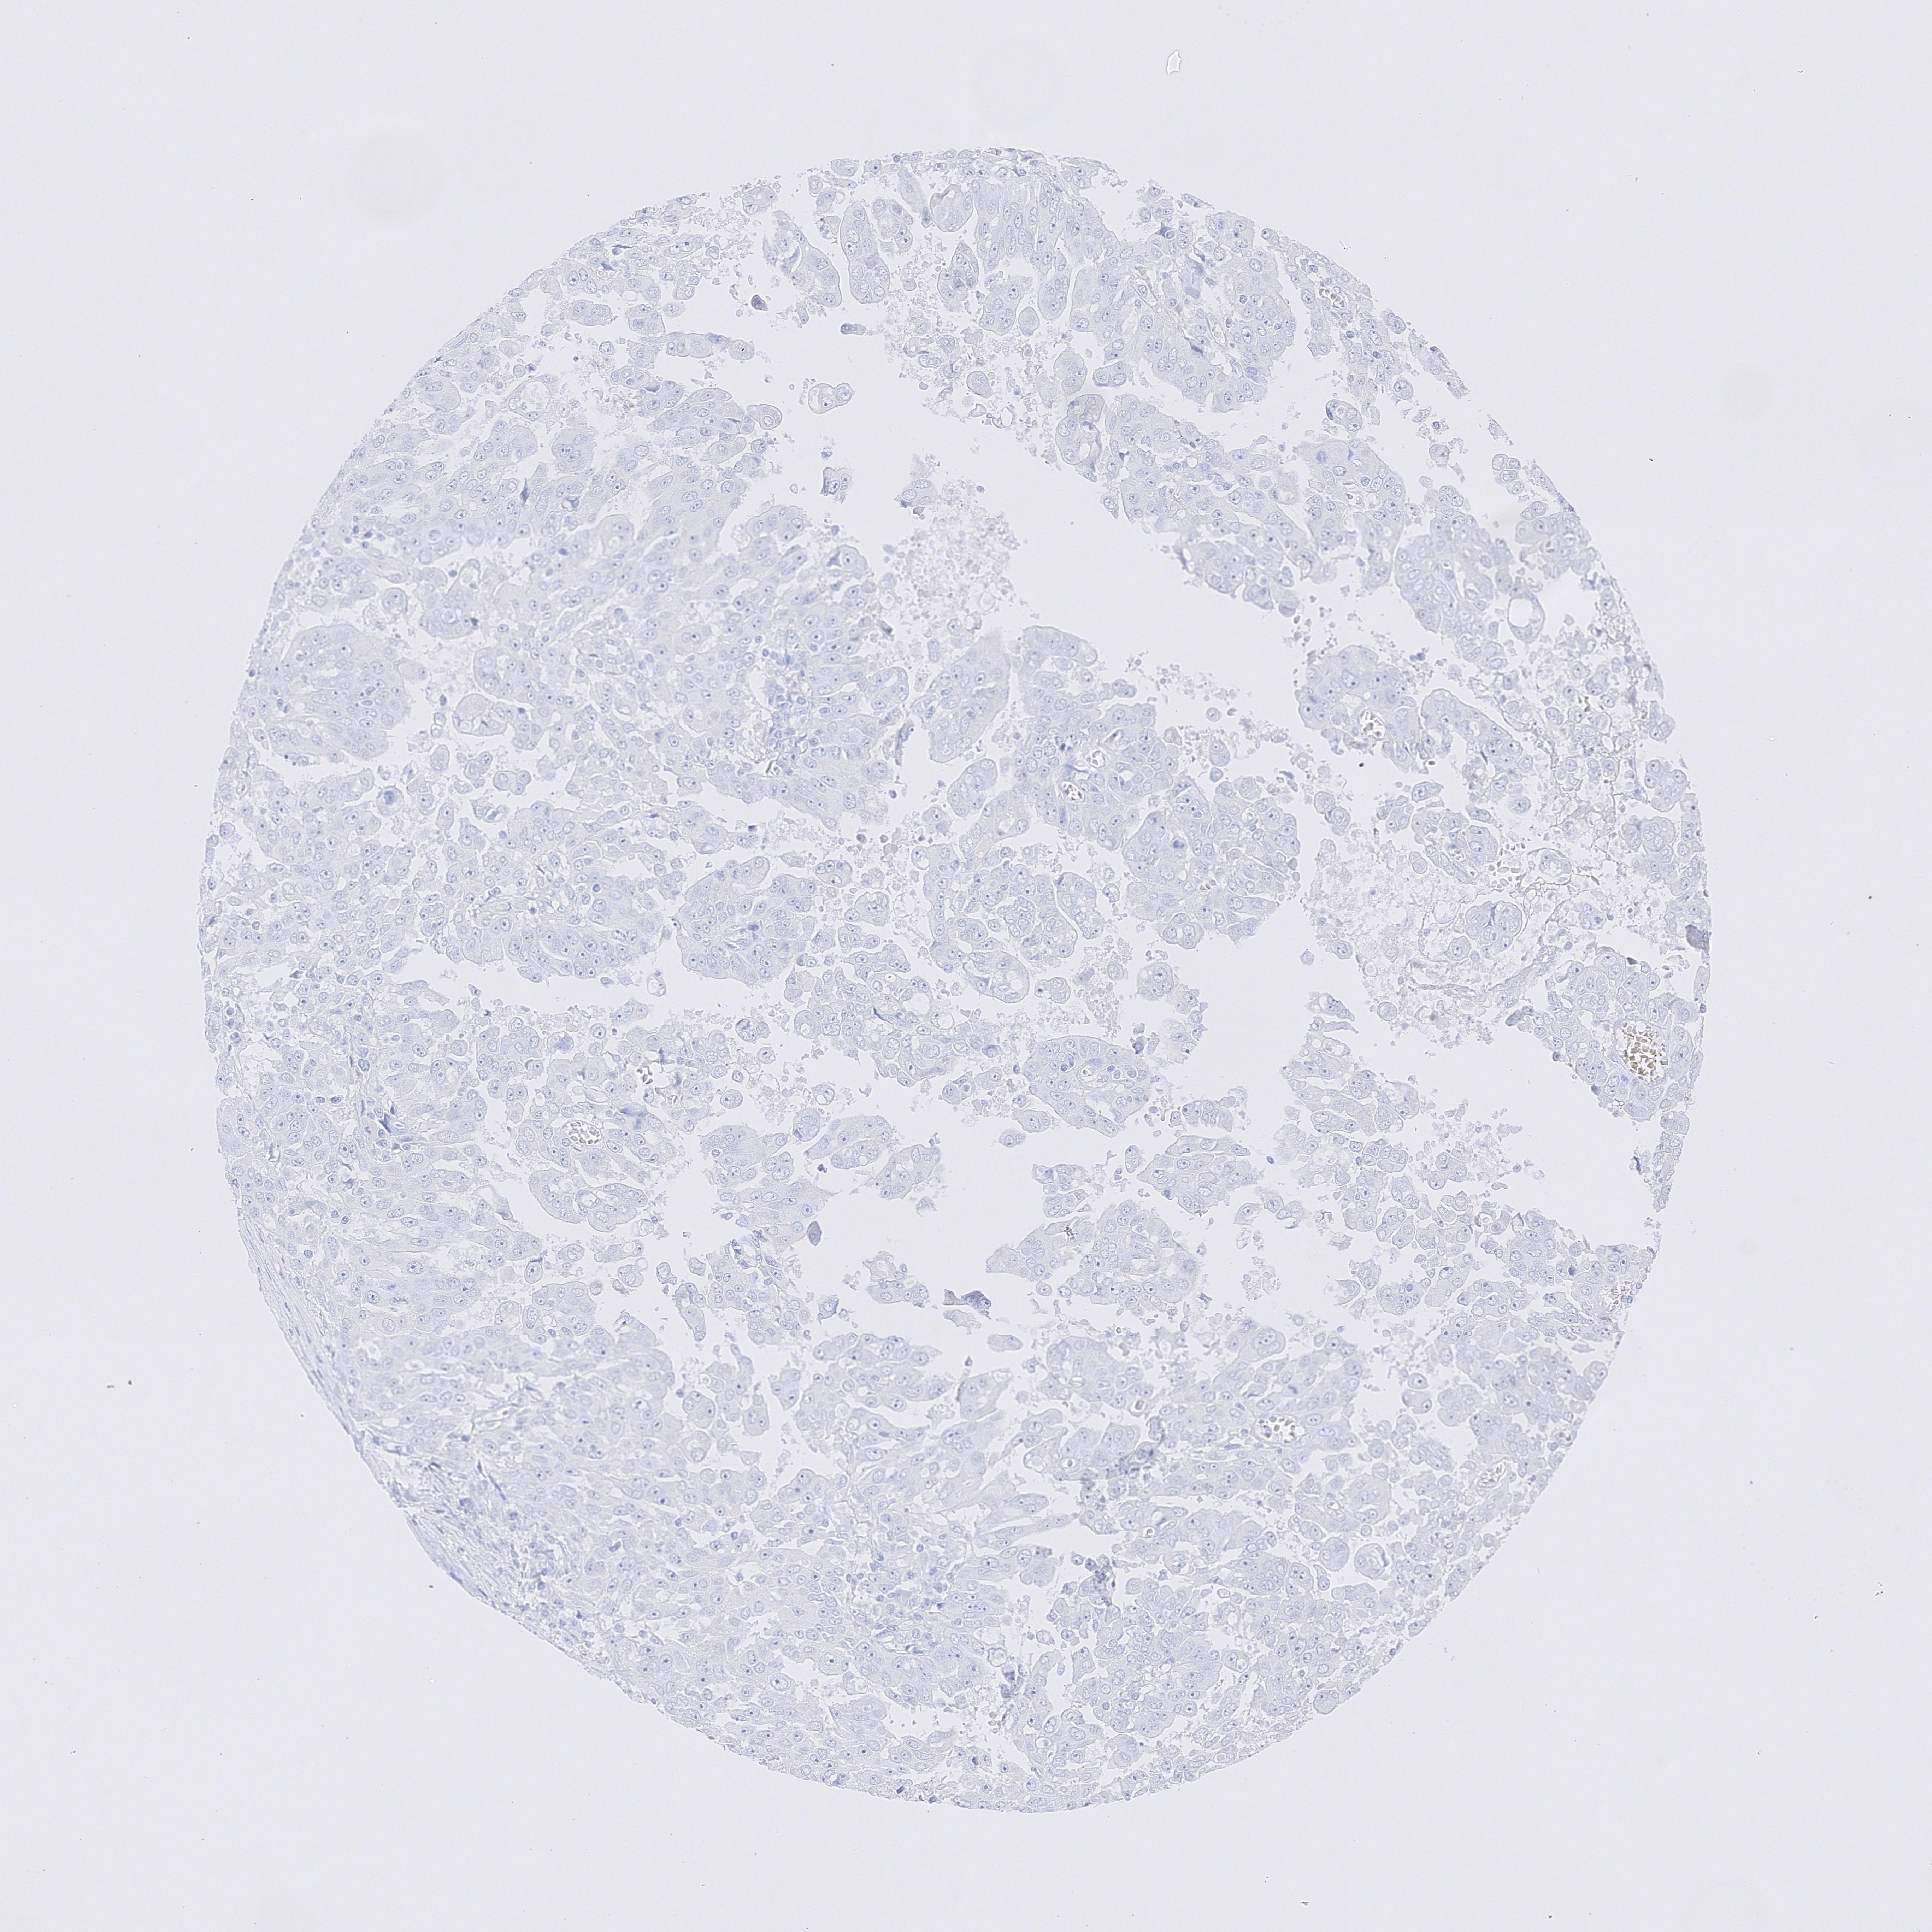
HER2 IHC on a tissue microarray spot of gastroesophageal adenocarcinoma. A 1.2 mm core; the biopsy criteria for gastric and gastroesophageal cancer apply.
Negative for HER2 by immunohistochemistry (score 0).